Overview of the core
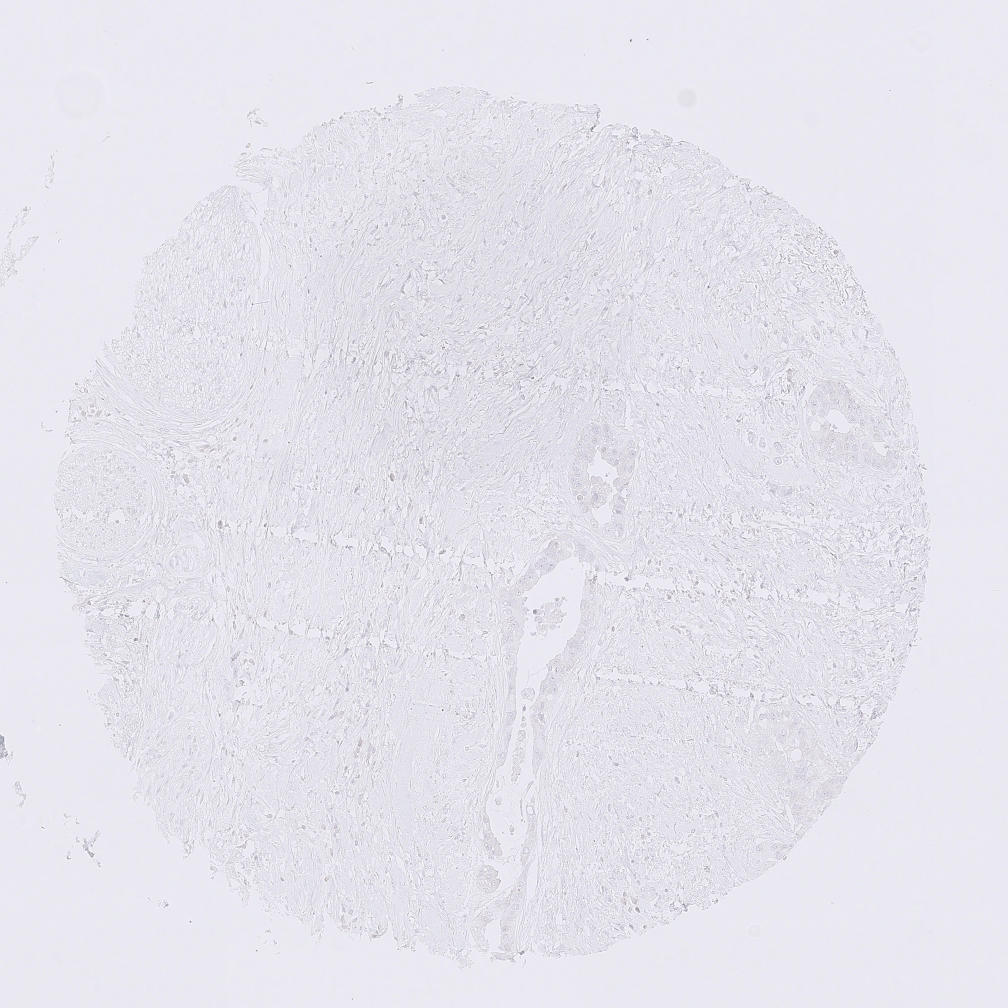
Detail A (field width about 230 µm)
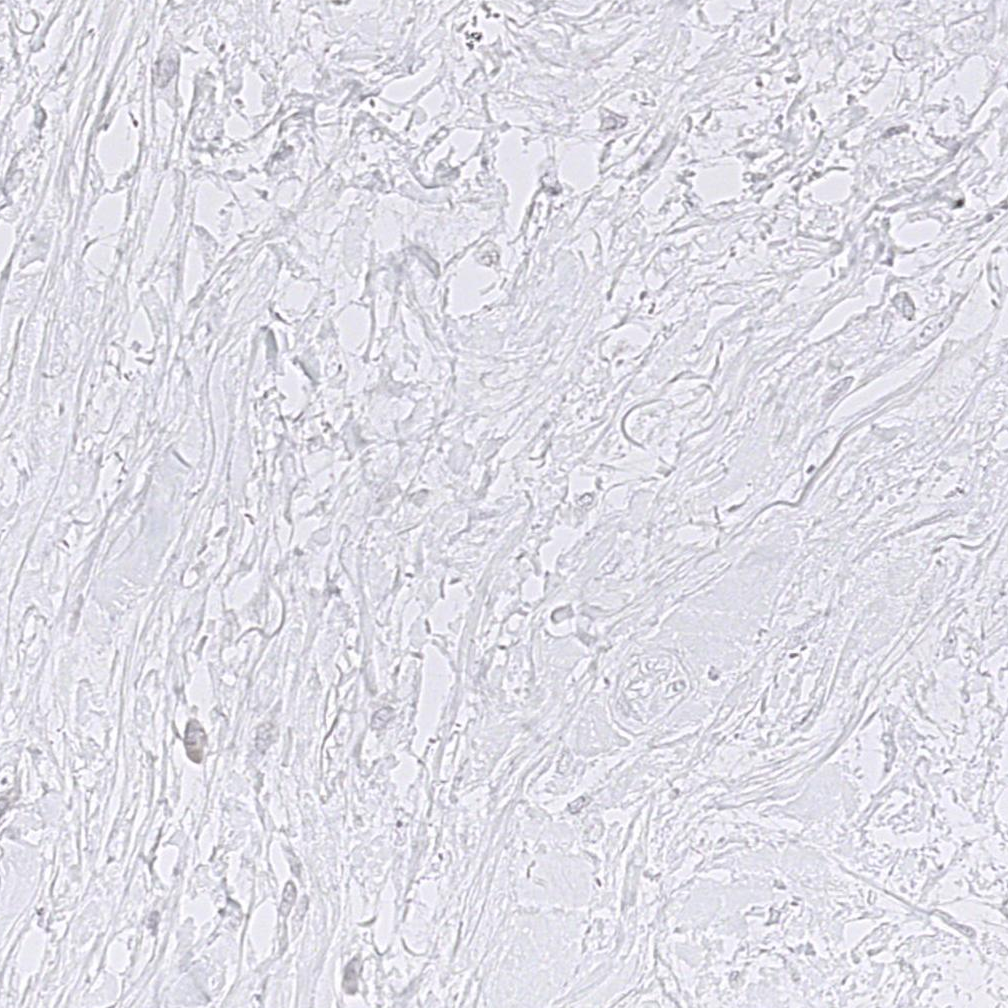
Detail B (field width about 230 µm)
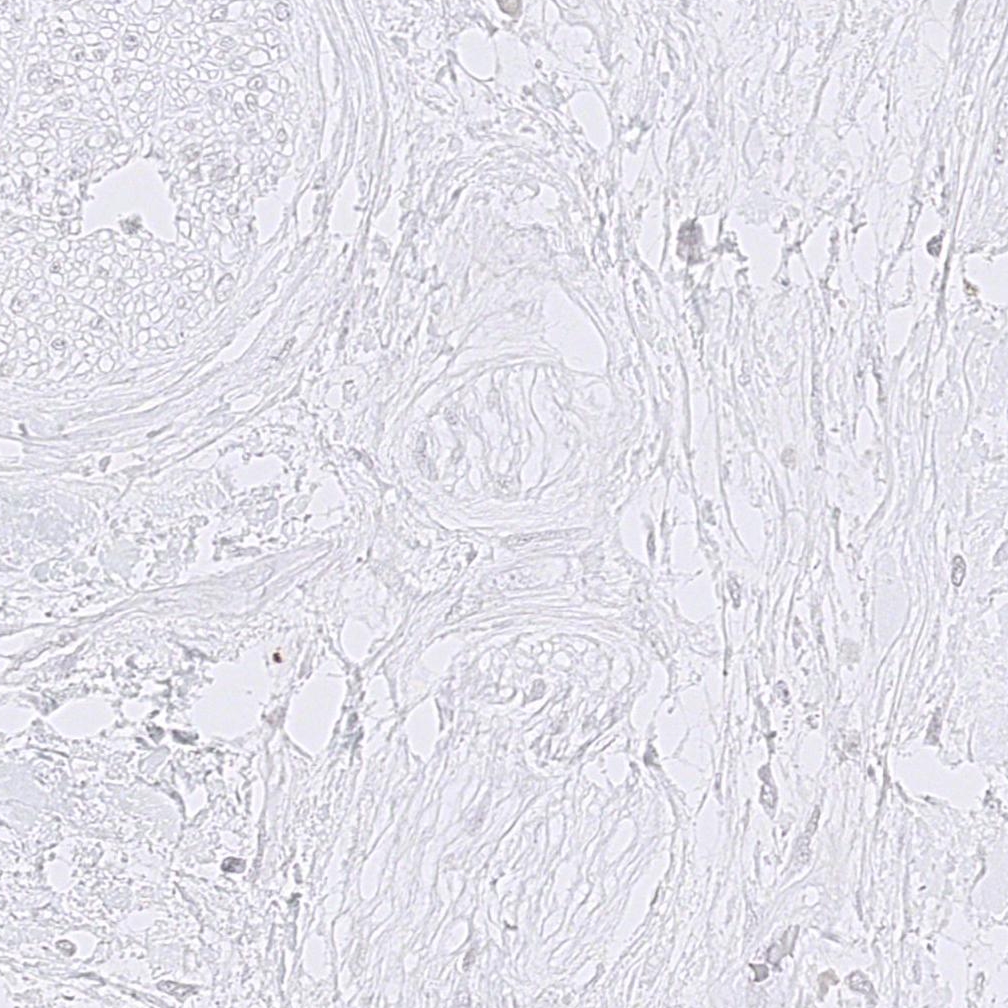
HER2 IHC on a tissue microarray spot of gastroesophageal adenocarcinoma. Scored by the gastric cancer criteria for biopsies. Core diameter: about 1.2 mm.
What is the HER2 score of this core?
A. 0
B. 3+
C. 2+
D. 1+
A. 0